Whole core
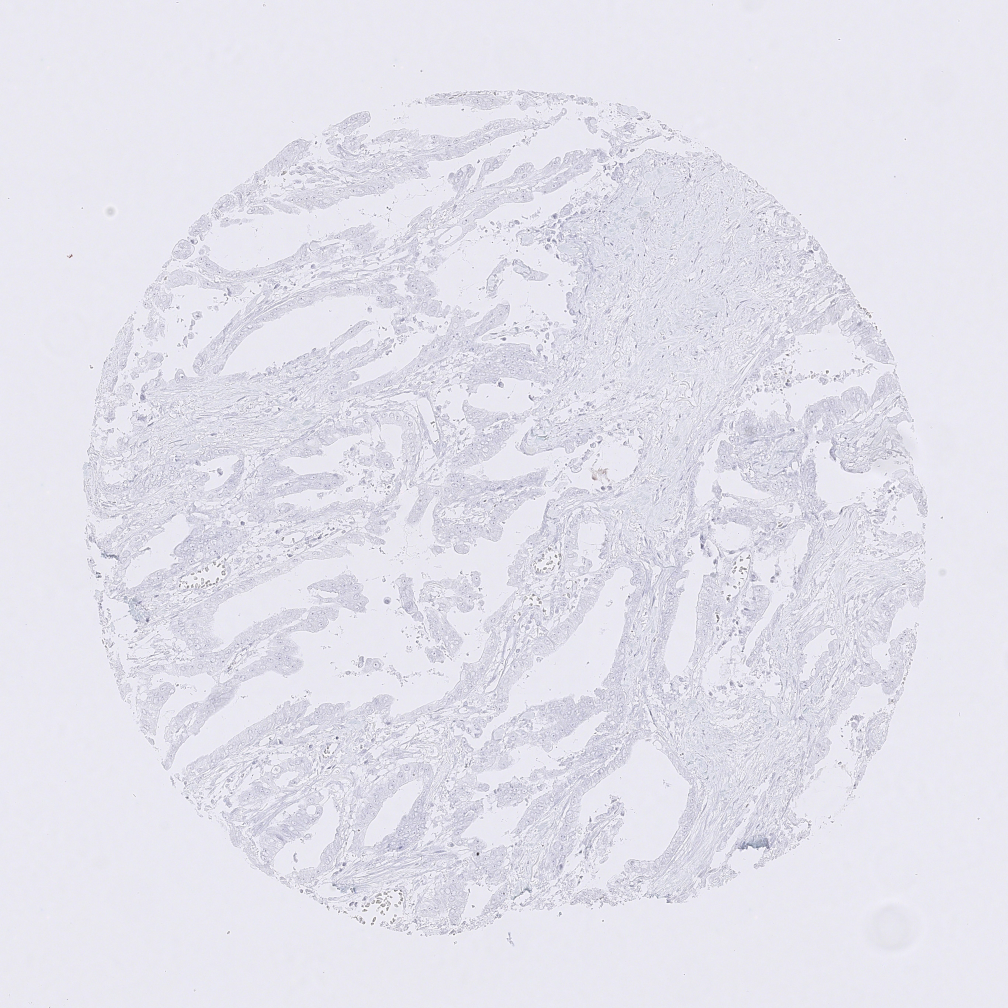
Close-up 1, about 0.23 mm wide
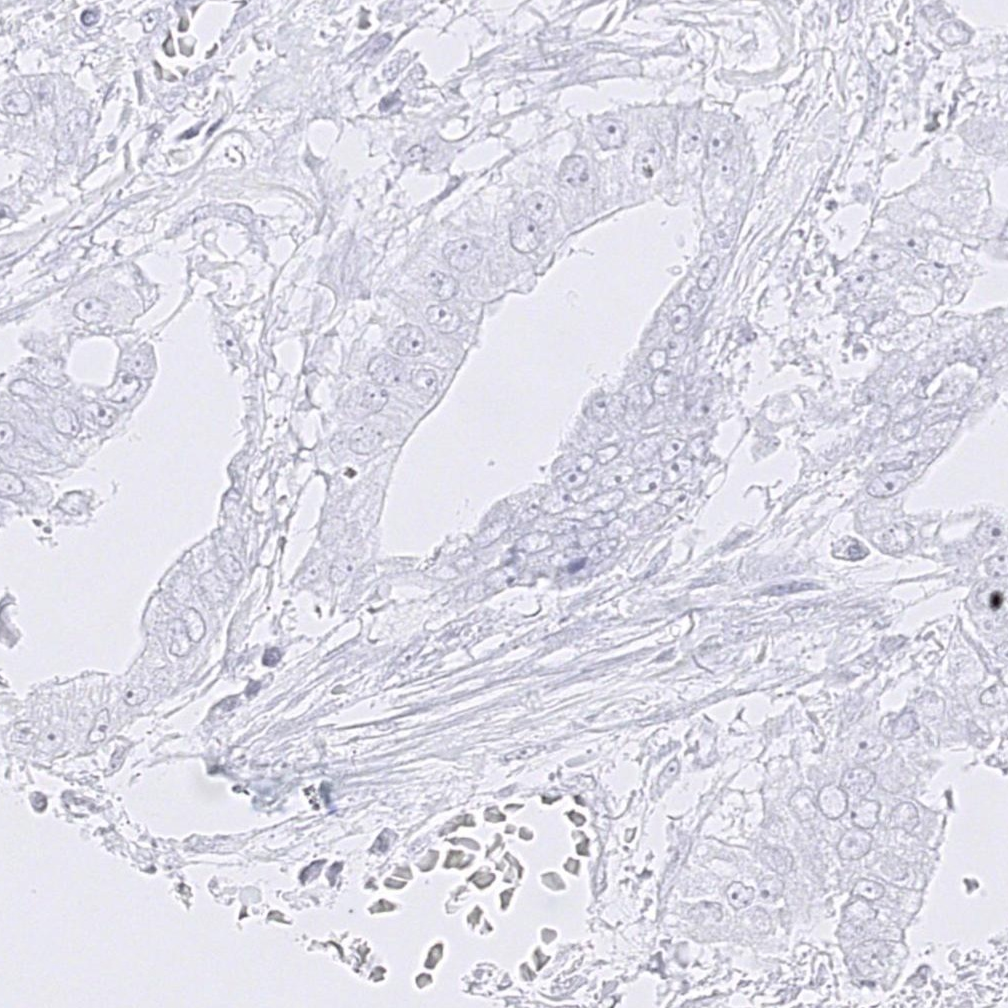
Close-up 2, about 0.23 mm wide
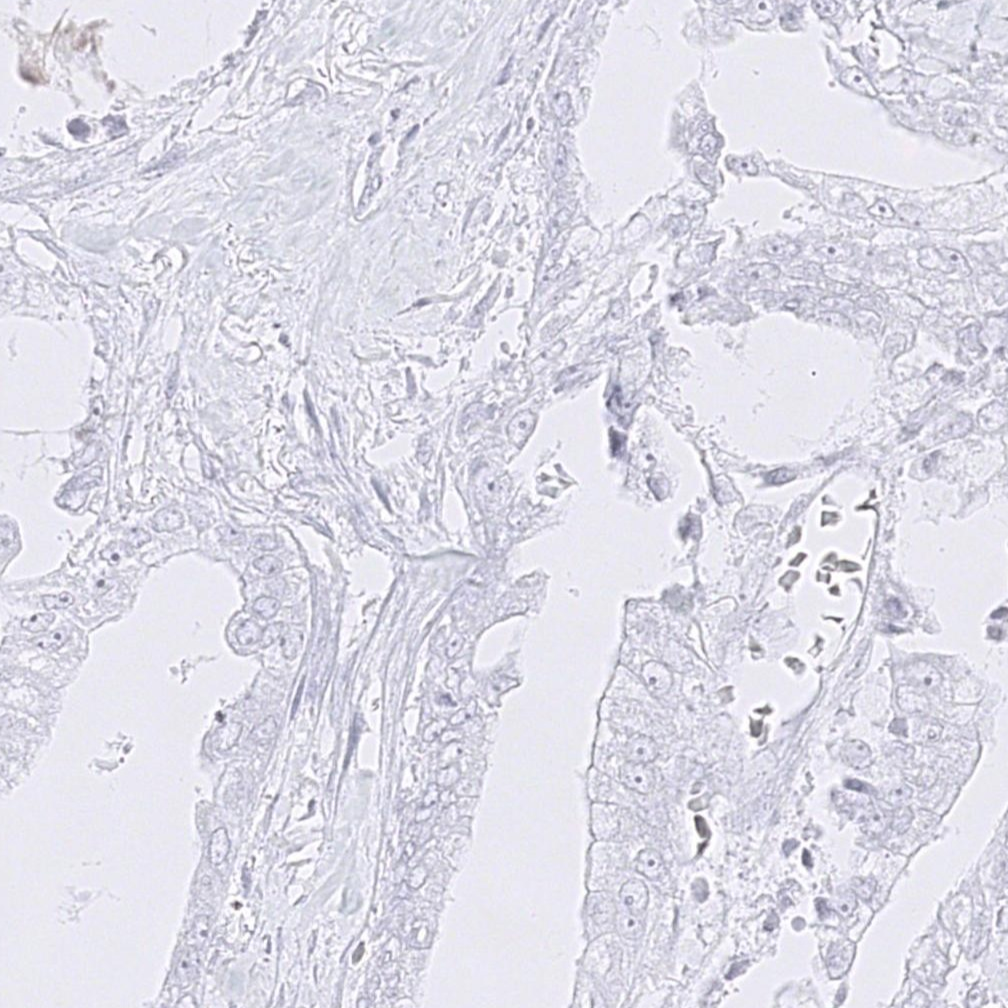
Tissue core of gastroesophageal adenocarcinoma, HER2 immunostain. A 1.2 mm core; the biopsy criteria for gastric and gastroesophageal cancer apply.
{"her2_score": "0", "interpretation": "negative"}